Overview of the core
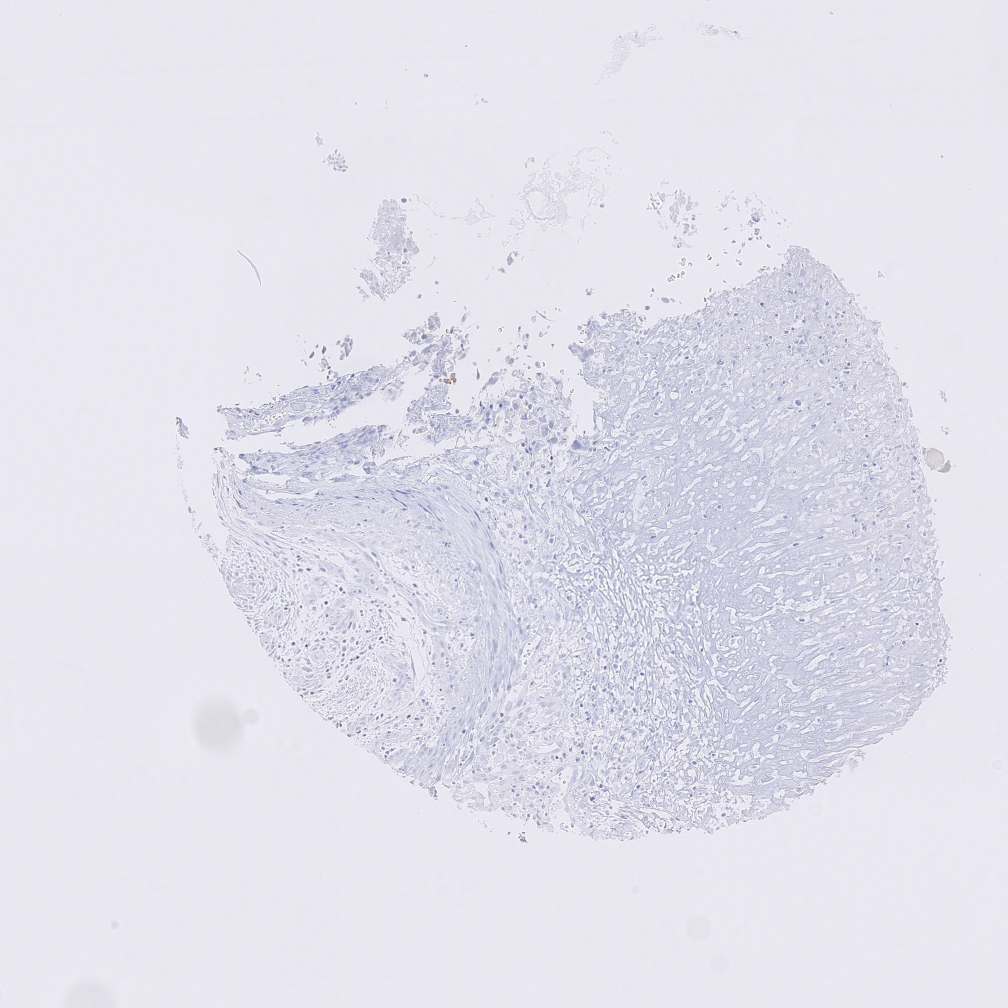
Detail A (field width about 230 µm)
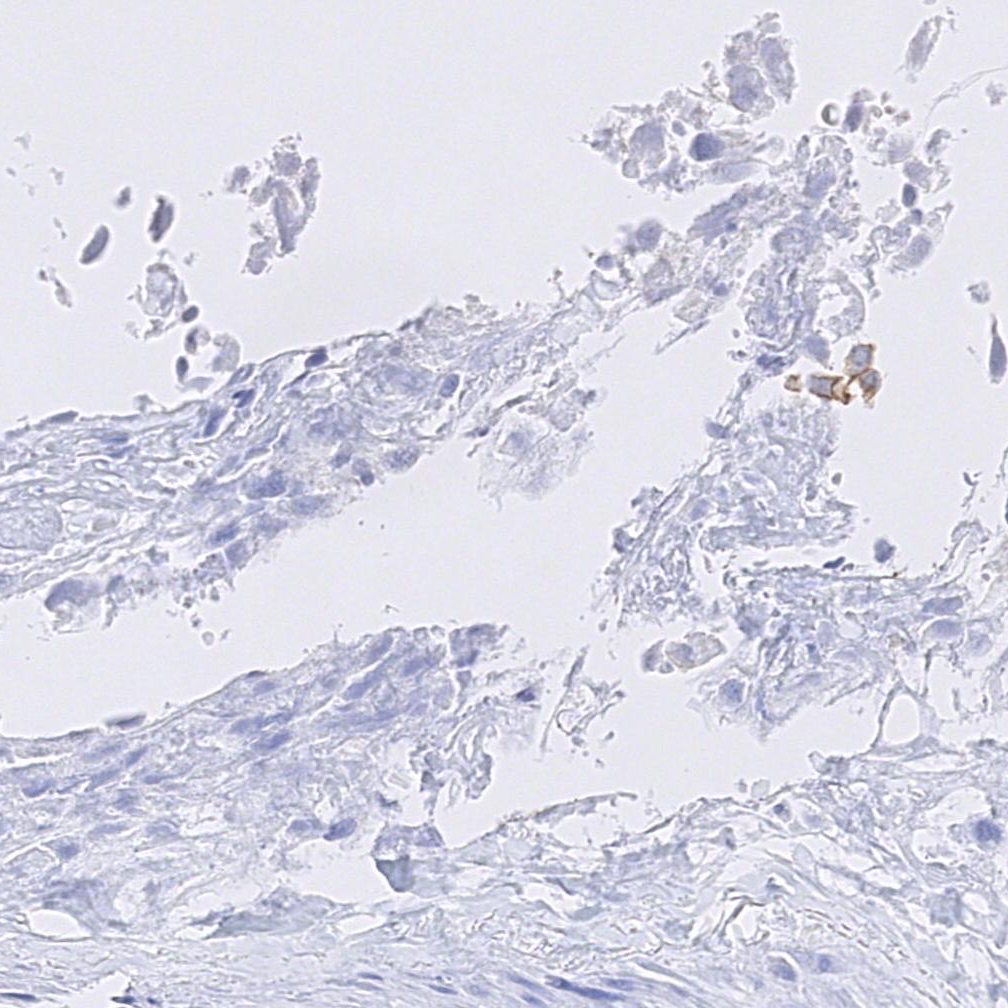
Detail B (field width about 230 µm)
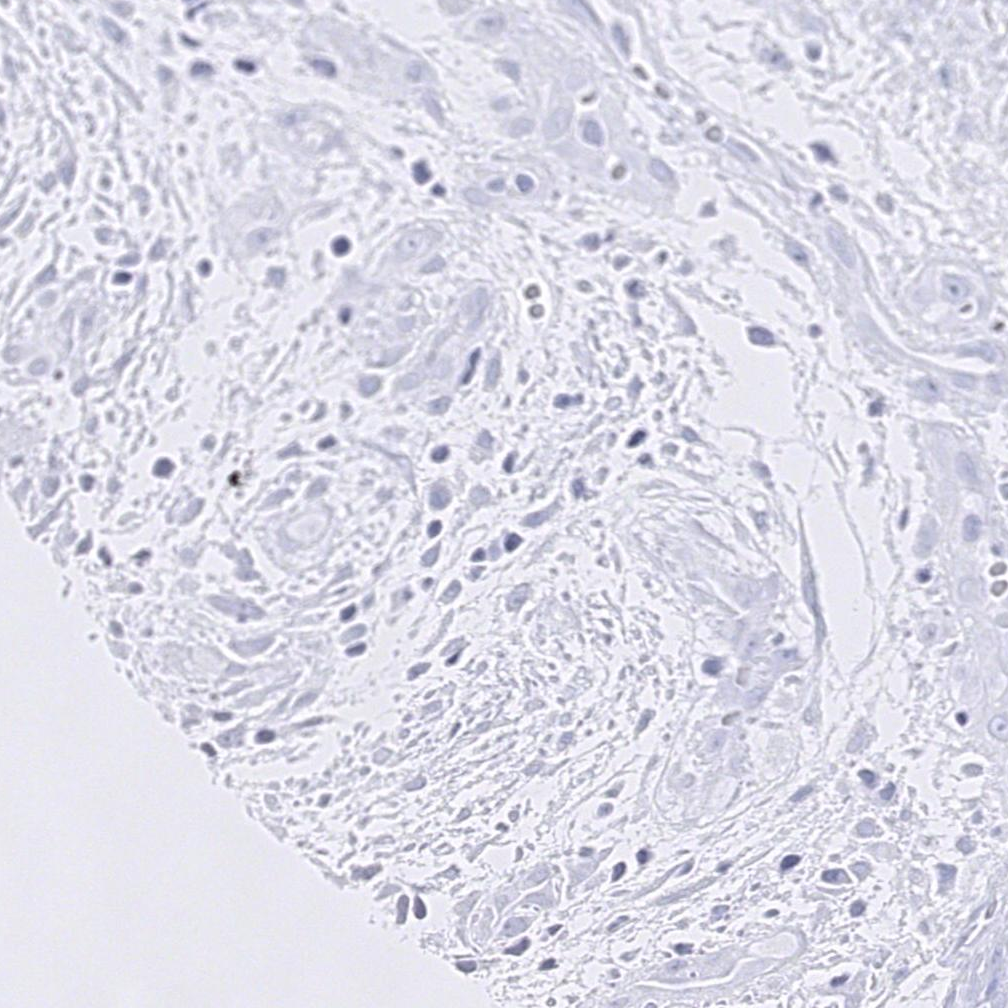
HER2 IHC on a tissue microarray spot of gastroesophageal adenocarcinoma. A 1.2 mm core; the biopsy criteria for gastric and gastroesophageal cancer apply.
IHC score 0, negative.